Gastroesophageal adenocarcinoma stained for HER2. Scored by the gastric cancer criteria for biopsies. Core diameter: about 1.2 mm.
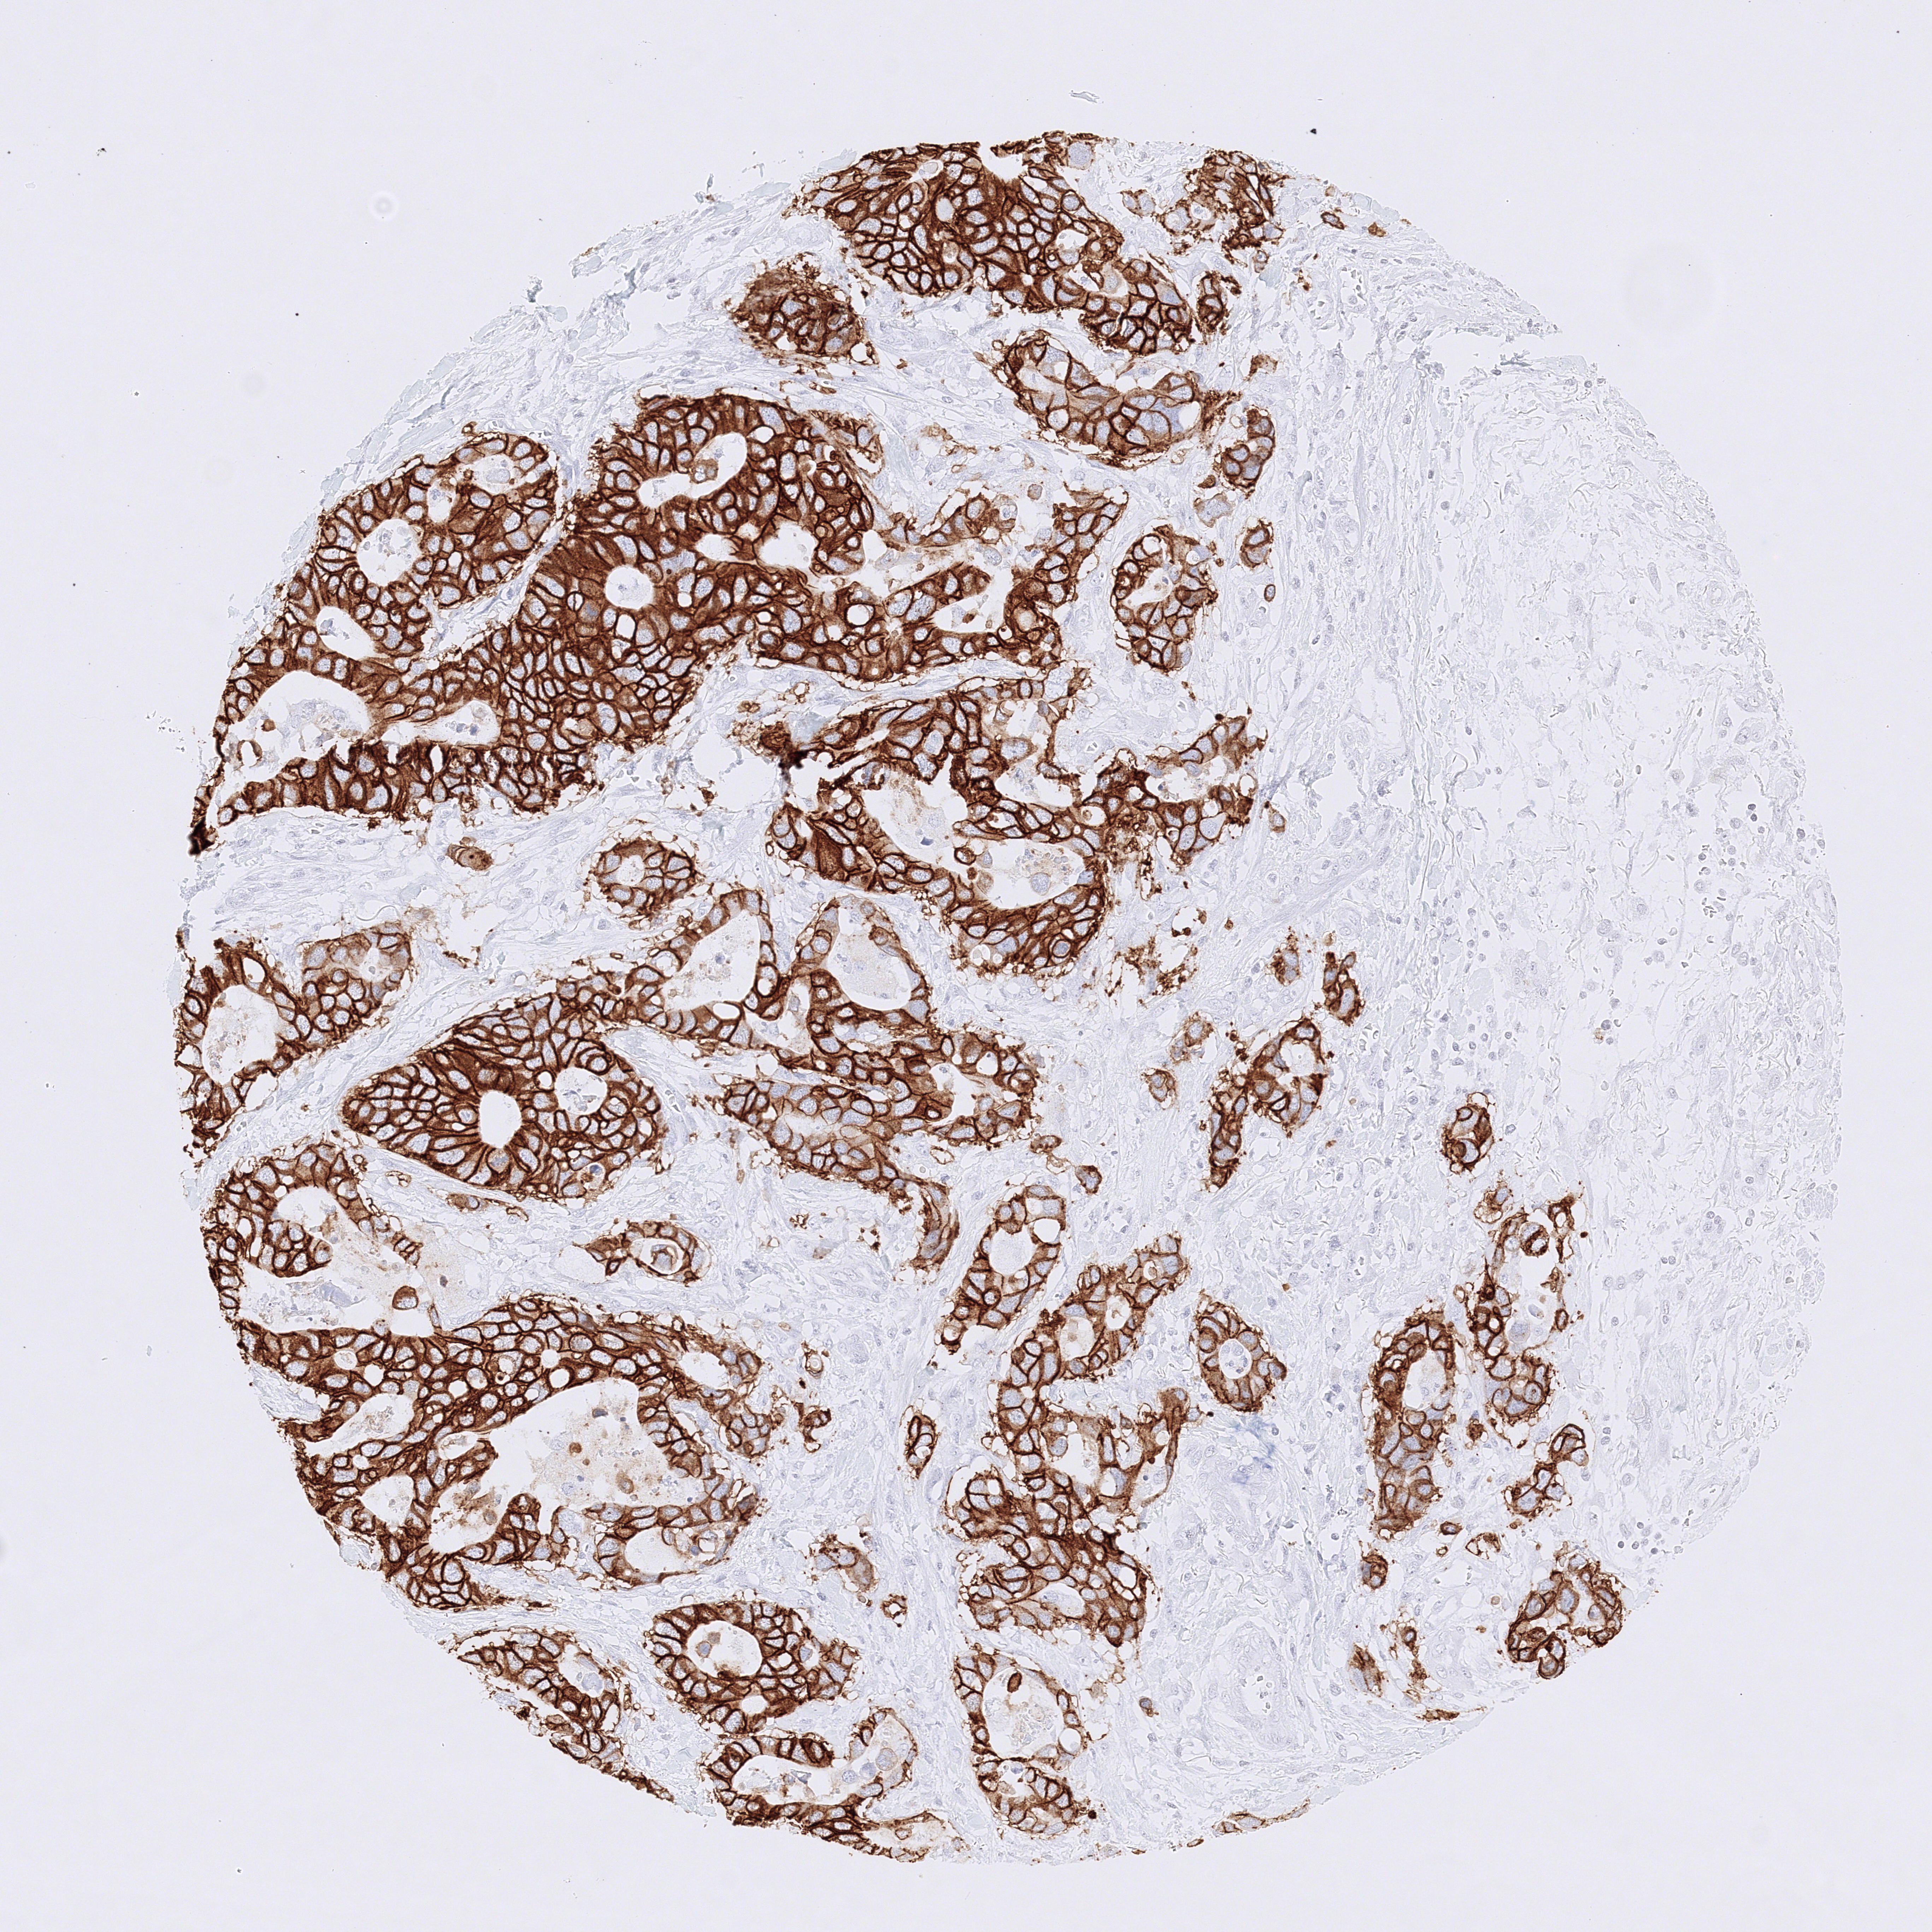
IHC score: 3+
Interpretation: positive